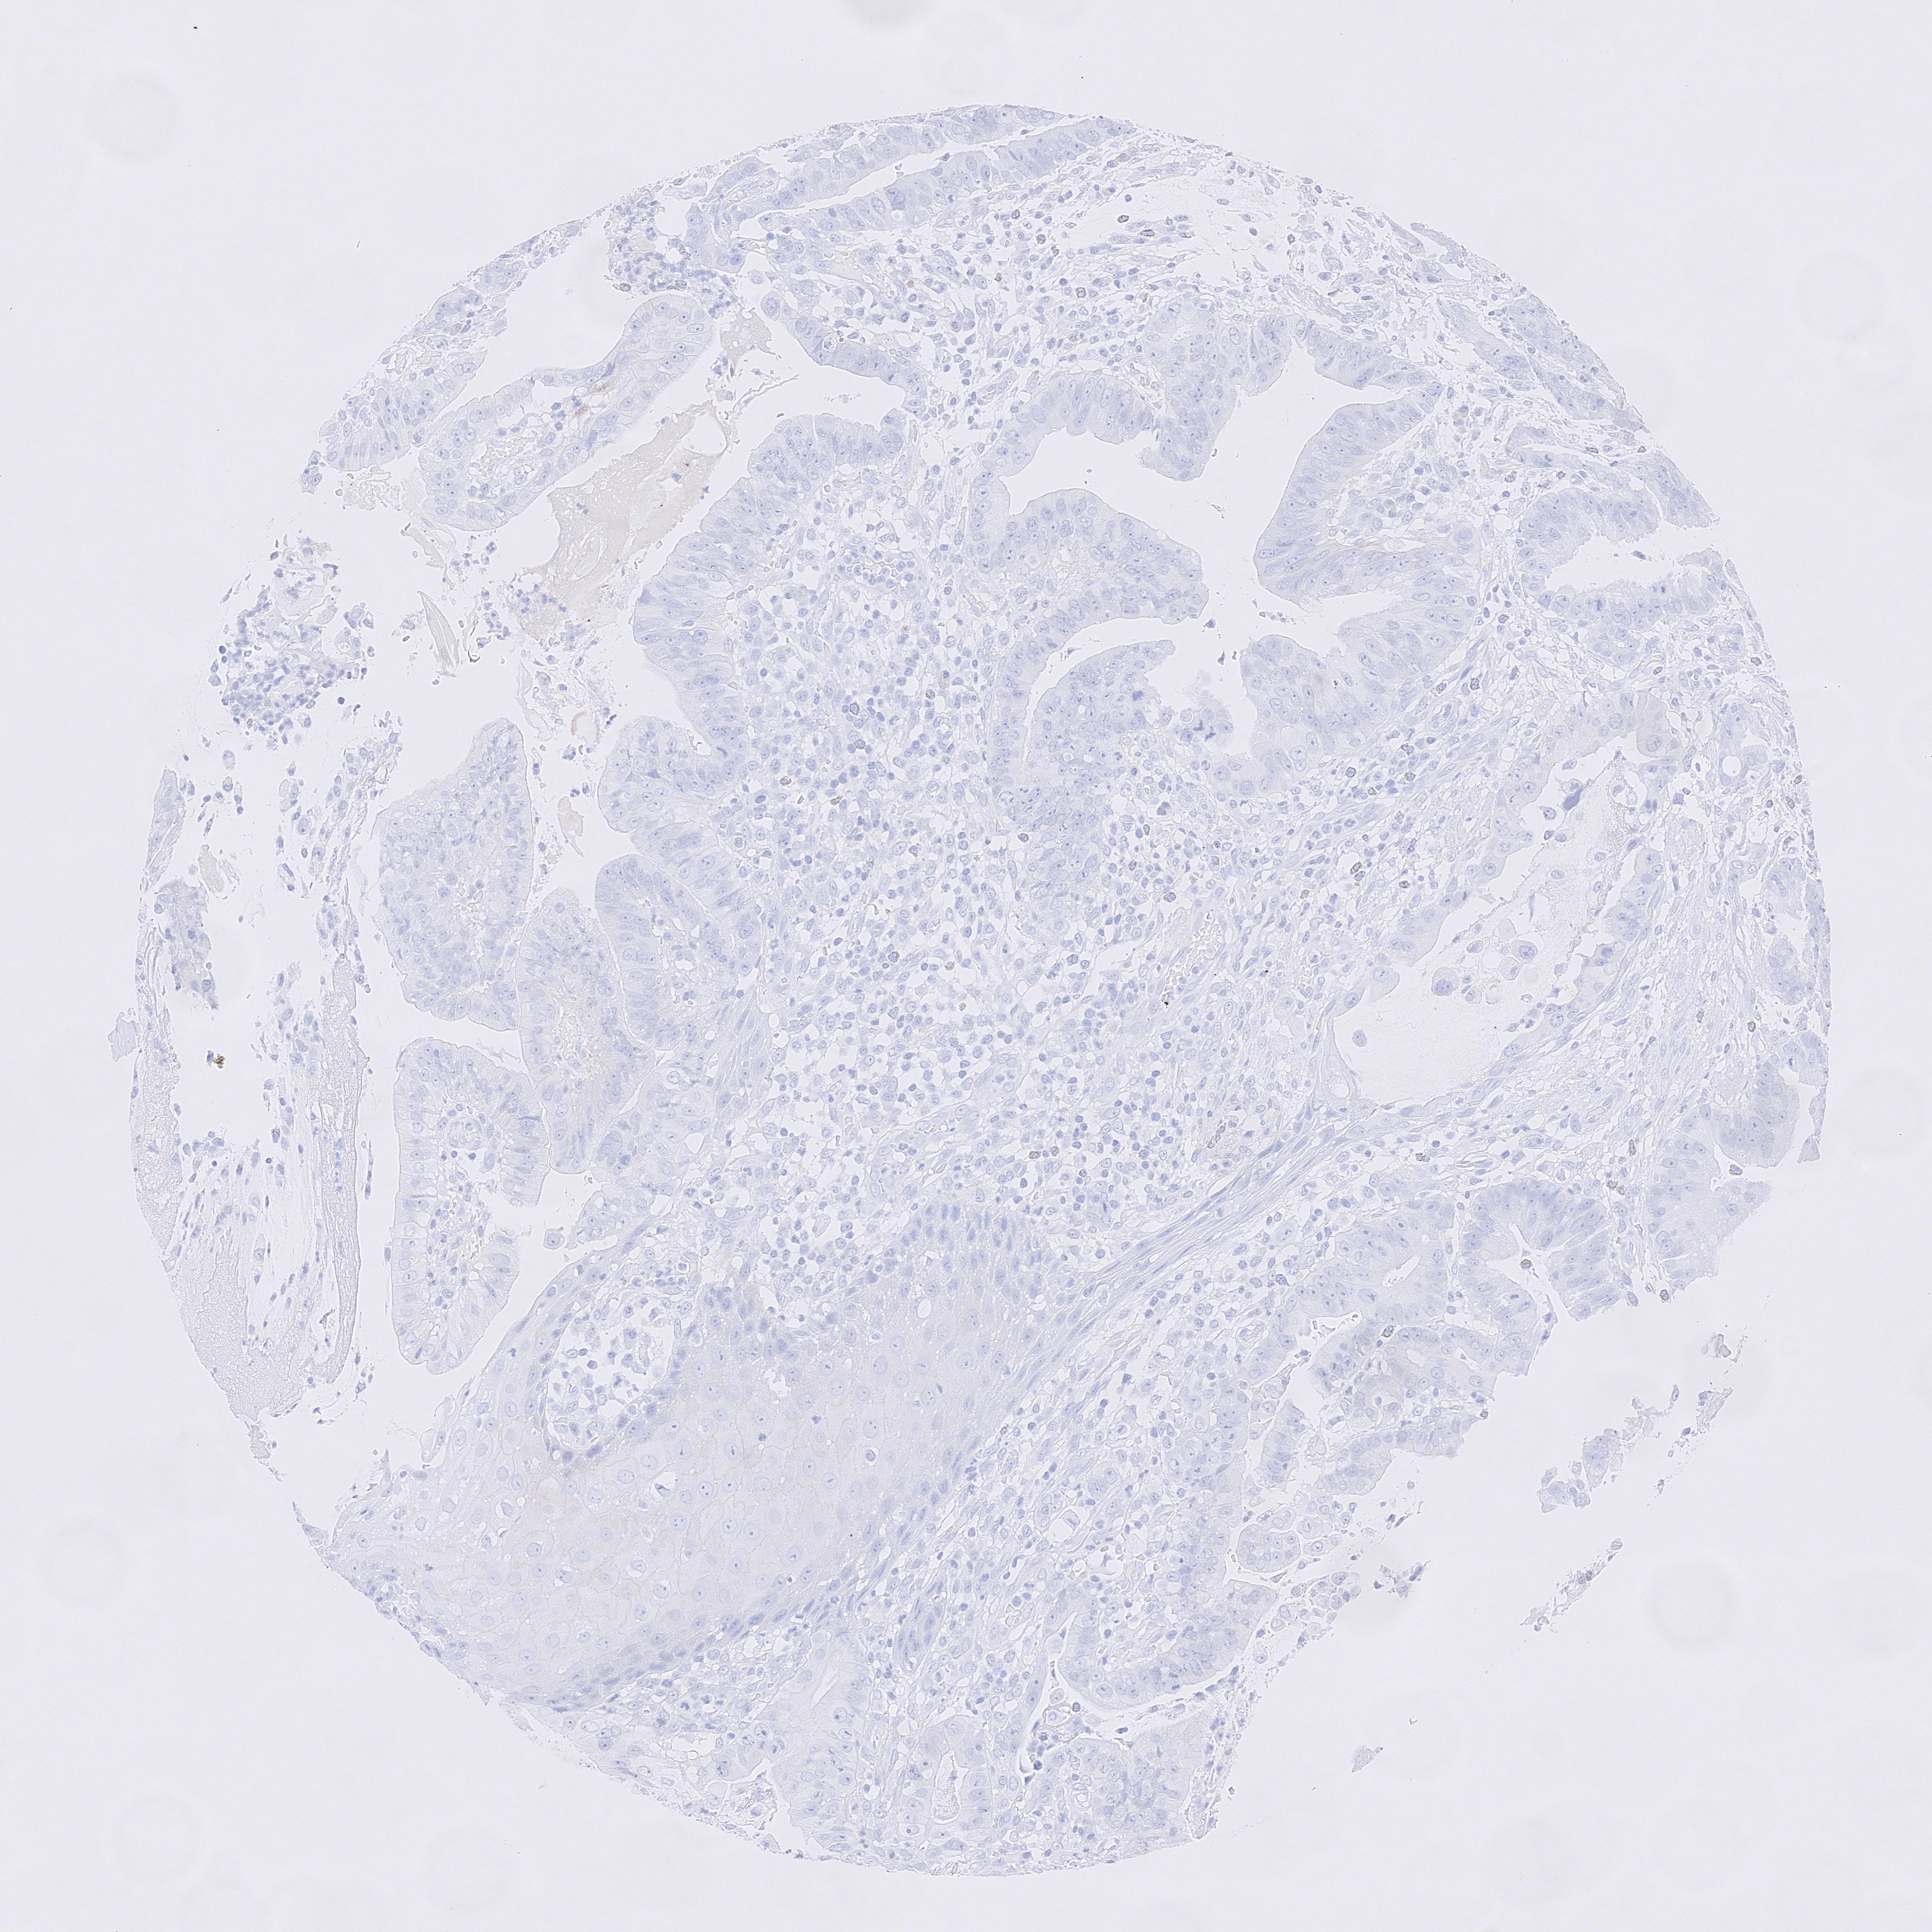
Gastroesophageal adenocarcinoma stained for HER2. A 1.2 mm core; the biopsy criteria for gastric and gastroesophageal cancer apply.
{"her2_ihc_score": "0", "interpretation": "negative"}